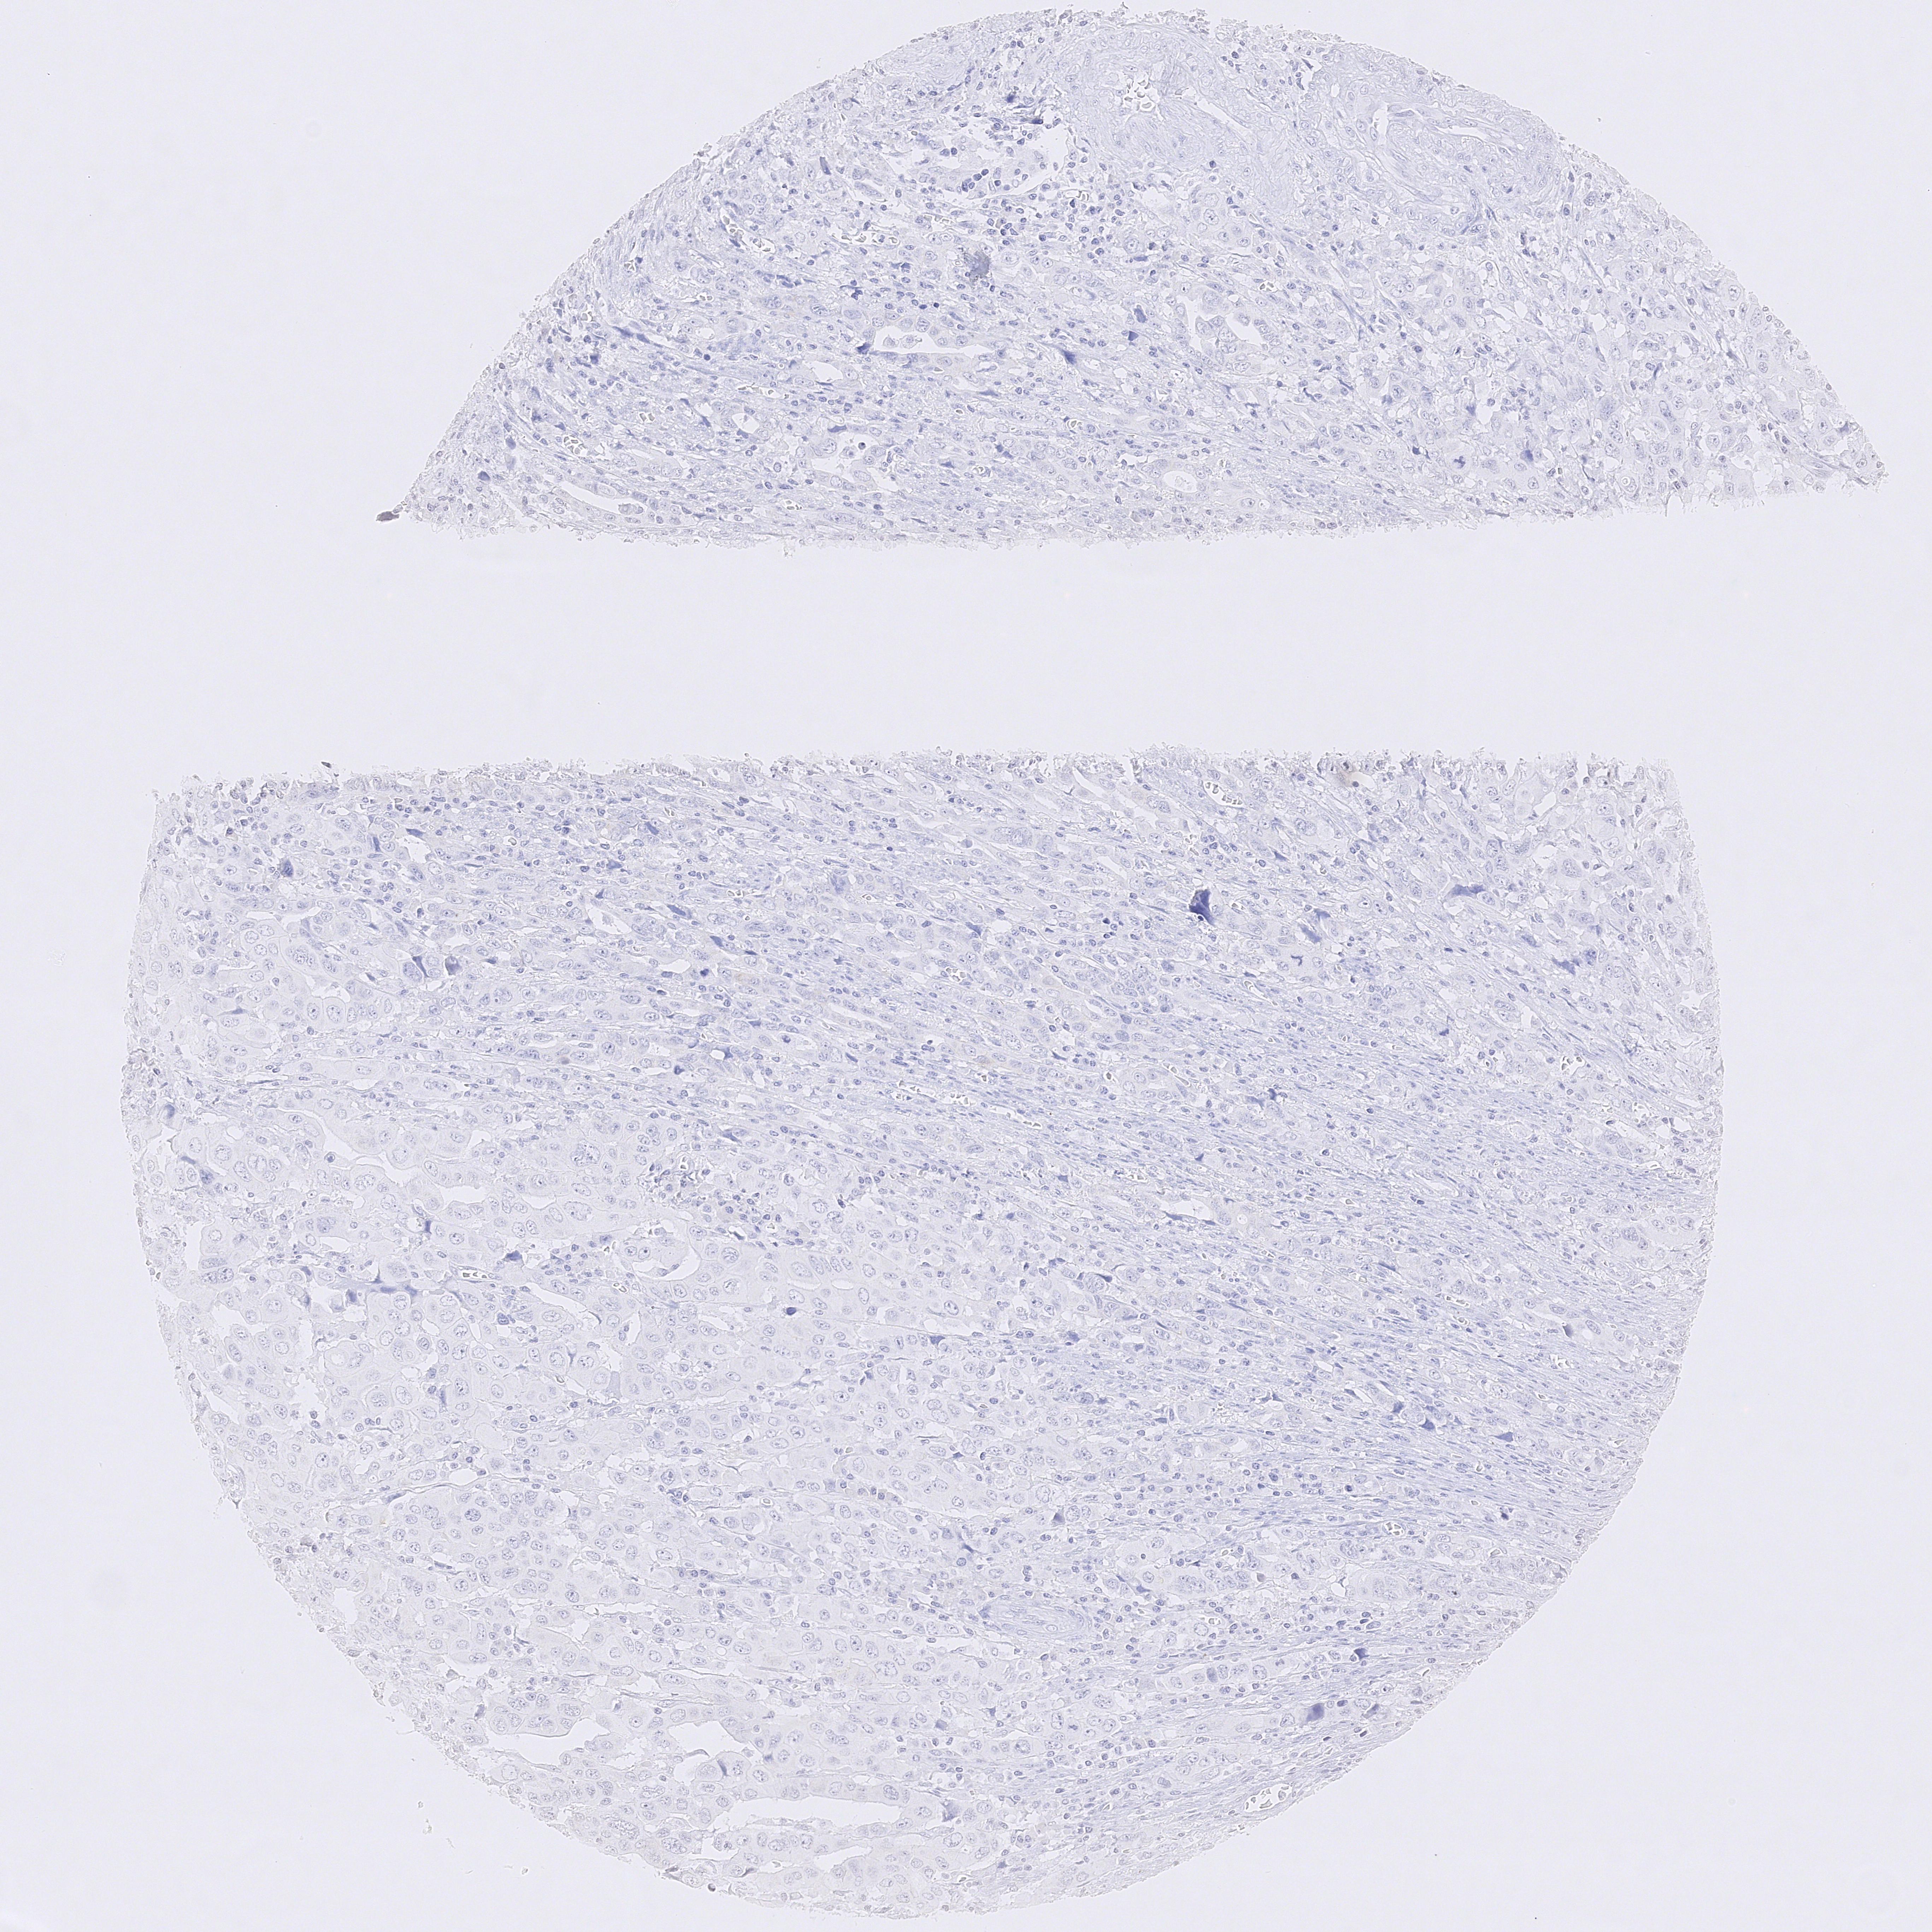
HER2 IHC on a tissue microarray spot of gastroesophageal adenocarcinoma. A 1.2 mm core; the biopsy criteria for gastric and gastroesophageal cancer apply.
HER2 score 0, negative.